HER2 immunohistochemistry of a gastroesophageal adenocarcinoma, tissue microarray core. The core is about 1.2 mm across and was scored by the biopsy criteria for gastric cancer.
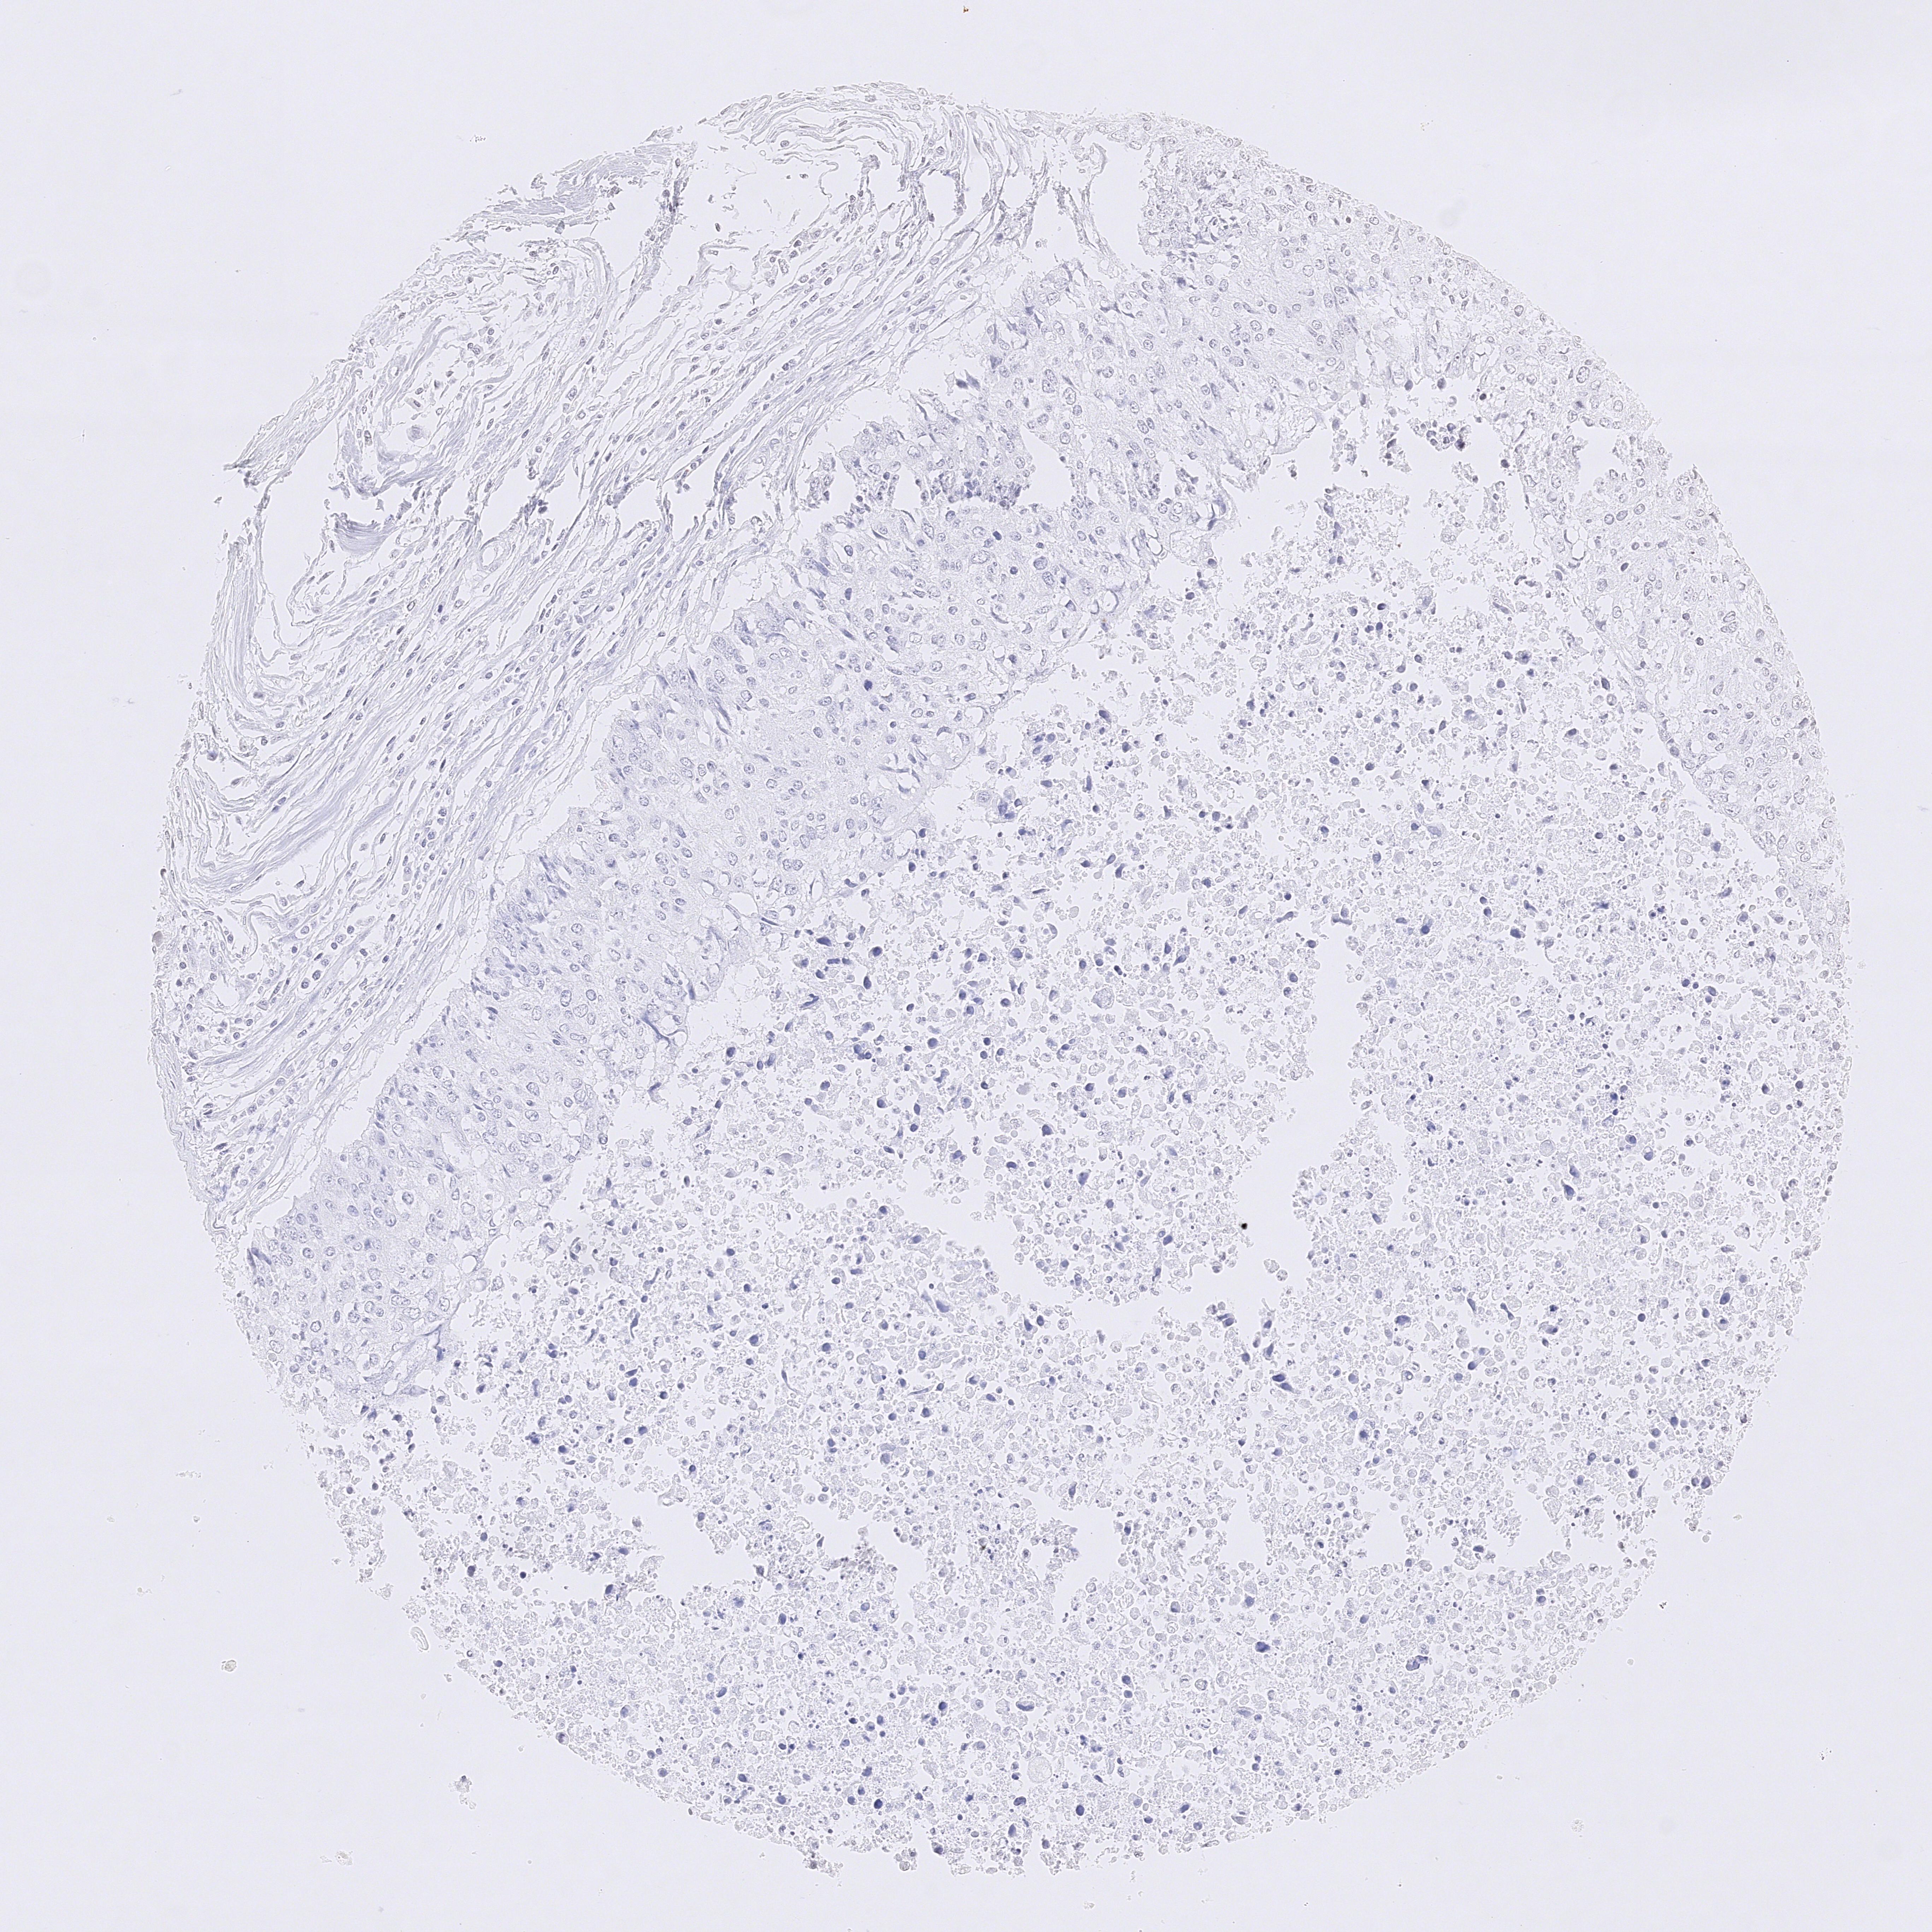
IHC score: 0 (negative).